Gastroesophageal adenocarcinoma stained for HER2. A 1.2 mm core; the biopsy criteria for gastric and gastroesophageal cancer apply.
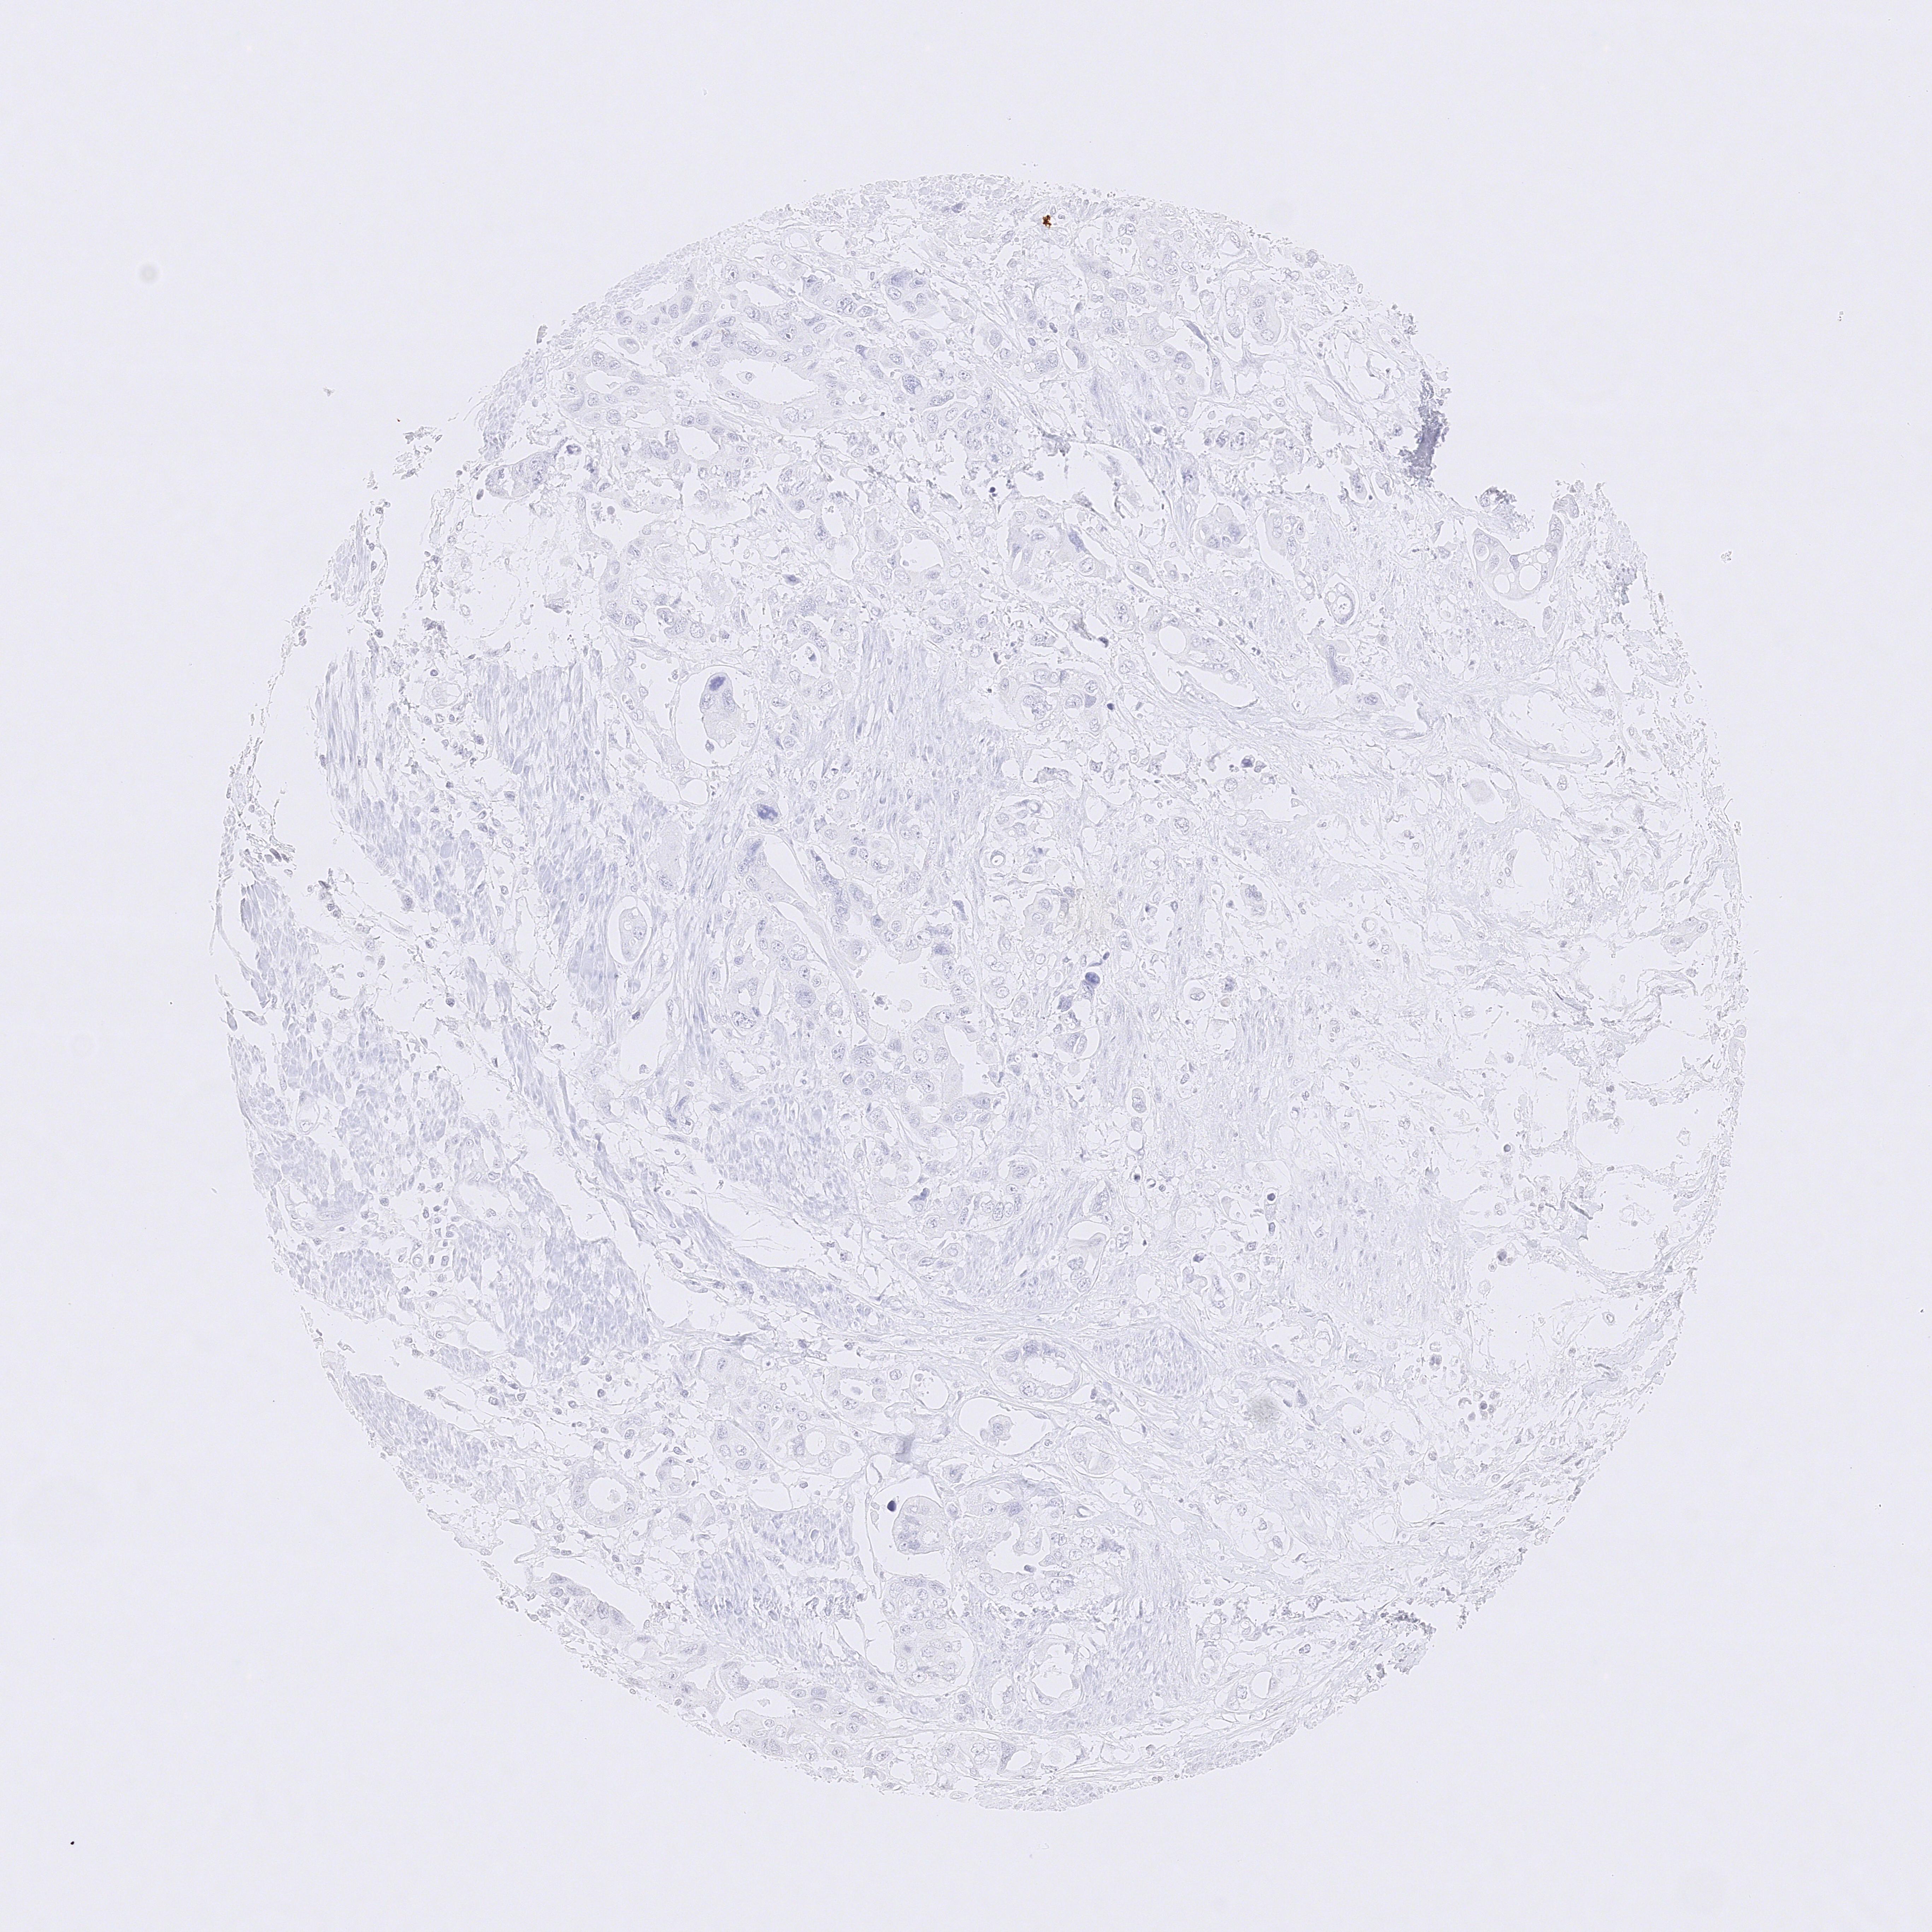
Score 0, which is negative.